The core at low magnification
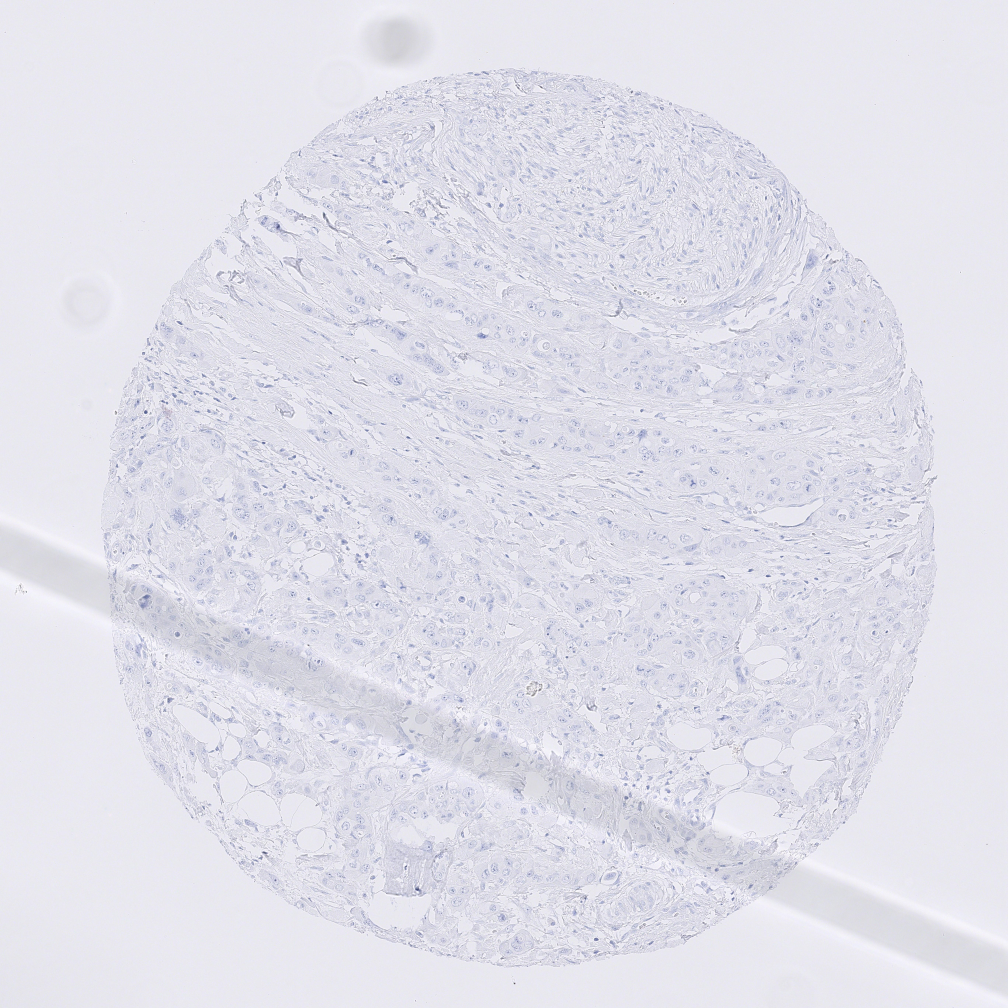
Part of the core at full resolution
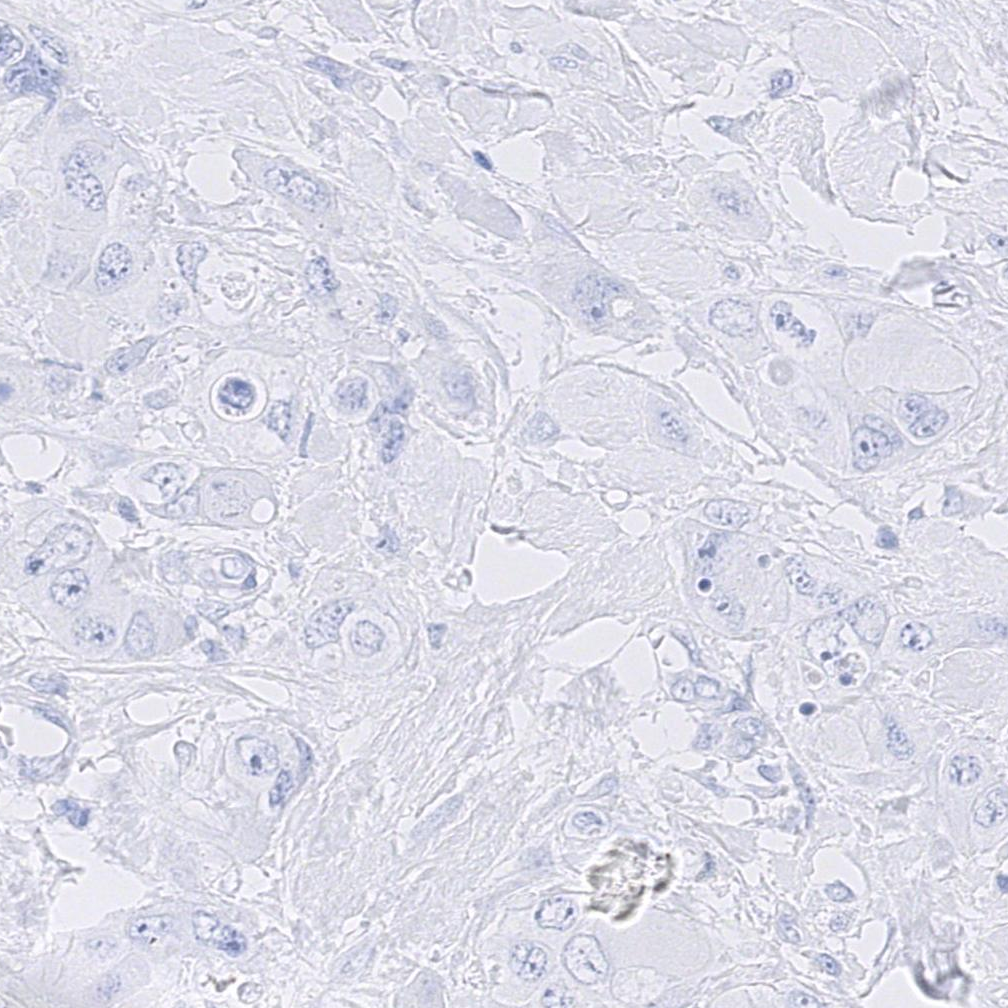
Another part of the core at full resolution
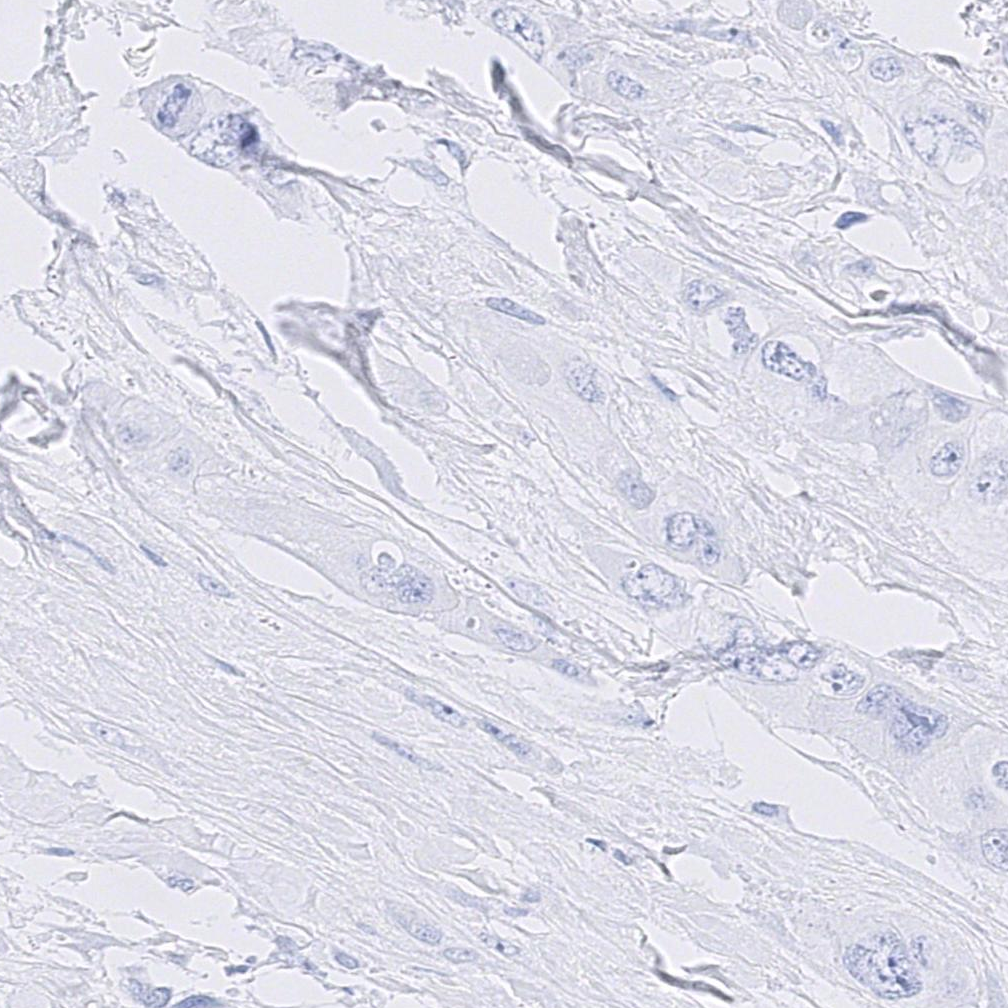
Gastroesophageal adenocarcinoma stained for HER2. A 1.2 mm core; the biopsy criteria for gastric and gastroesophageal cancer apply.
HER2 IHC score: 0
Interpretation: negative